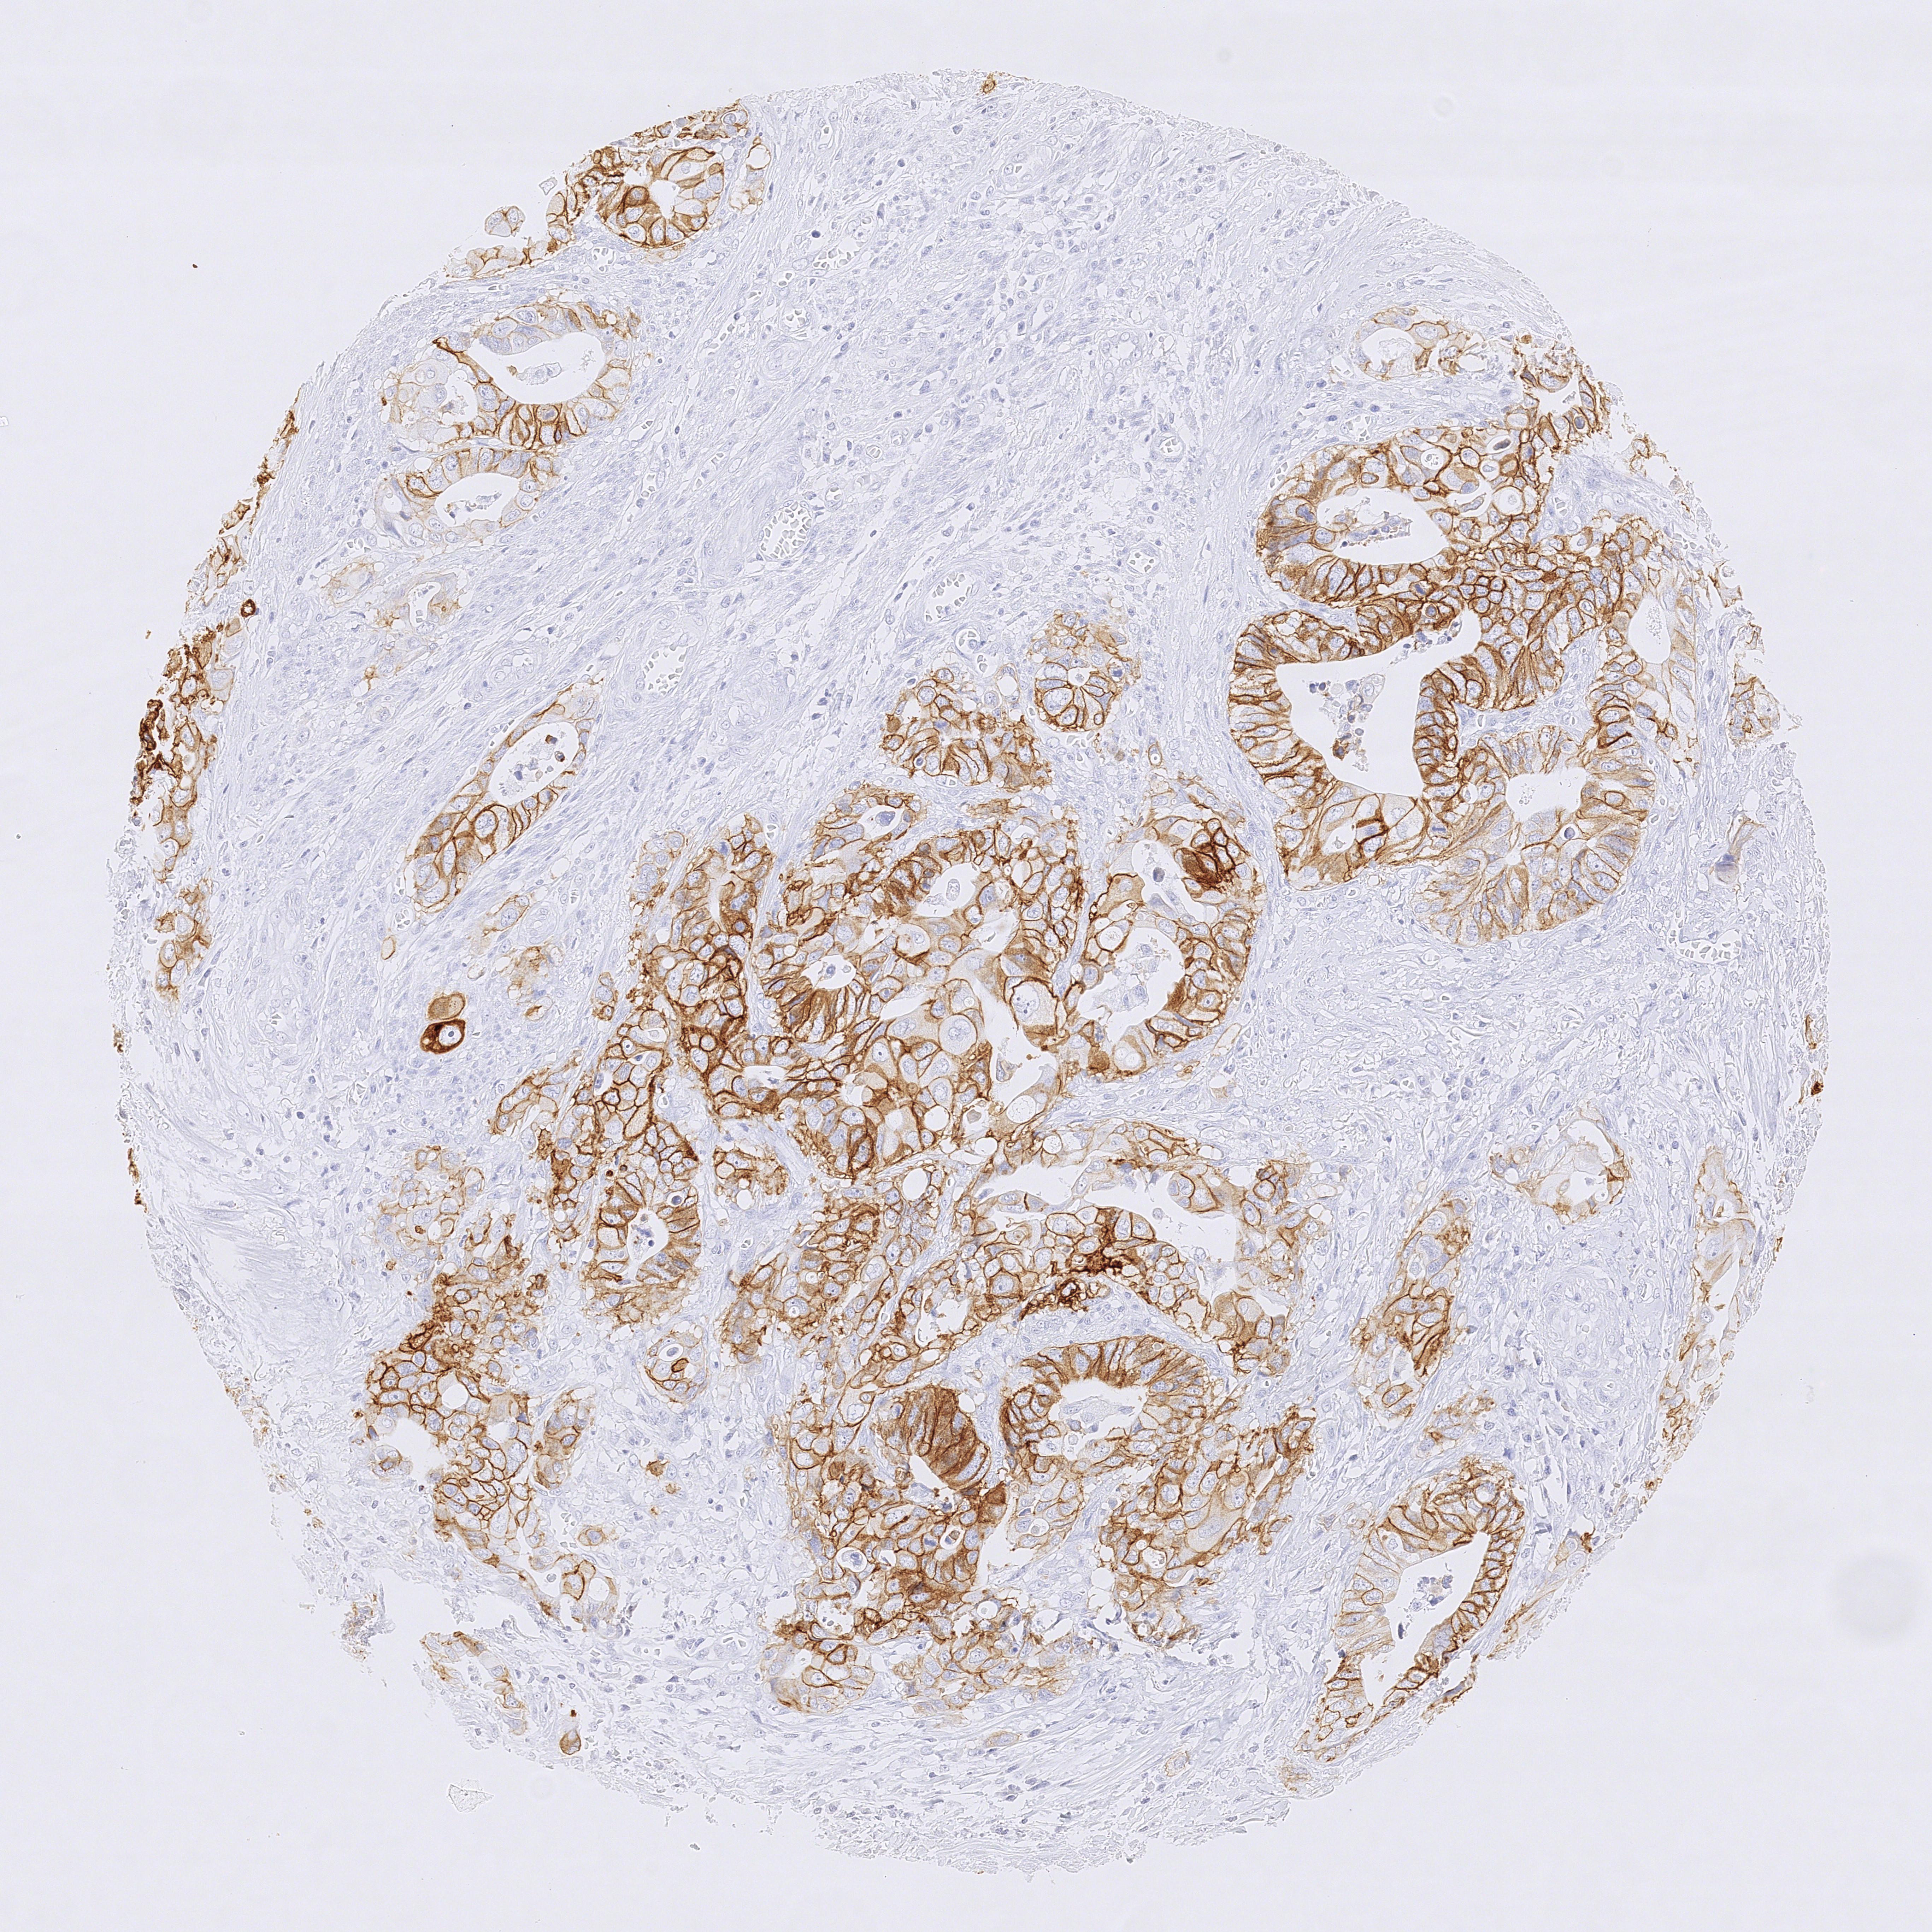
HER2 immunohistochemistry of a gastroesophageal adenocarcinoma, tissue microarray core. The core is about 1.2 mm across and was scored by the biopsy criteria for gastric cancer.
IHC score: 3+
Interpretation: positive